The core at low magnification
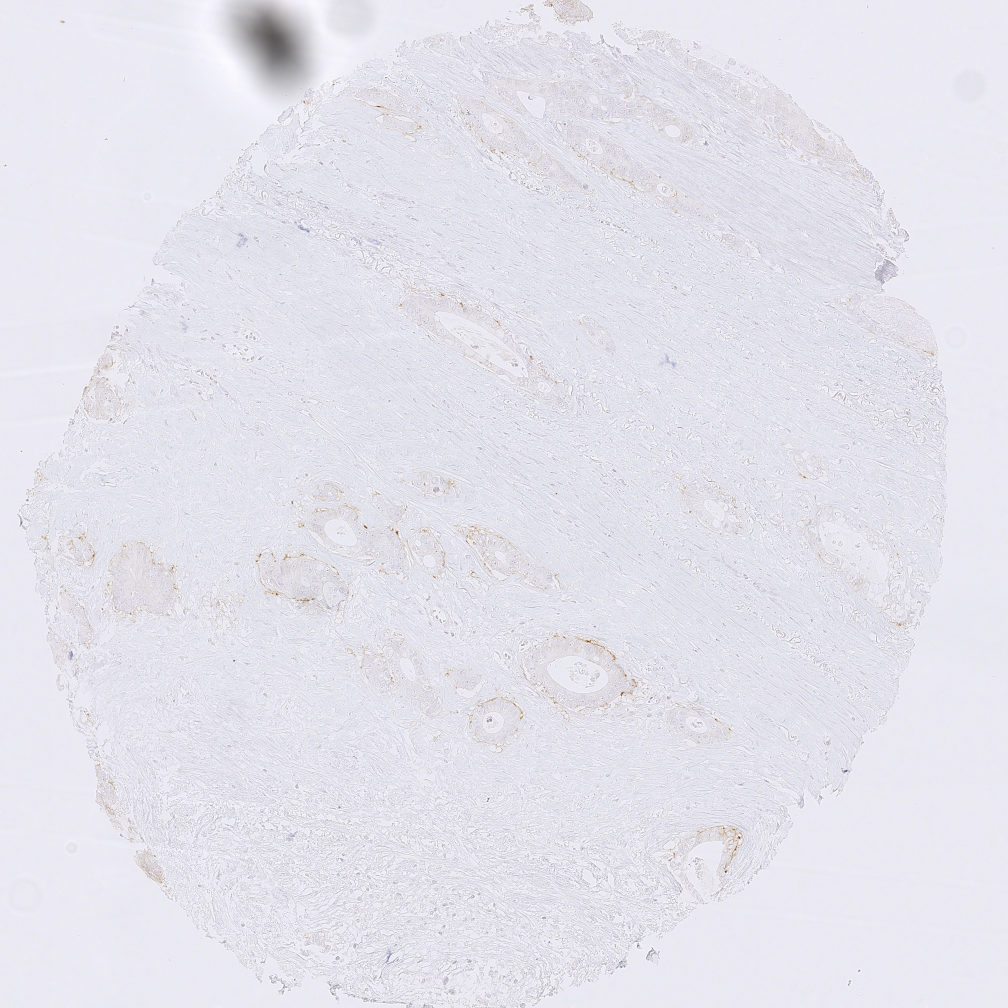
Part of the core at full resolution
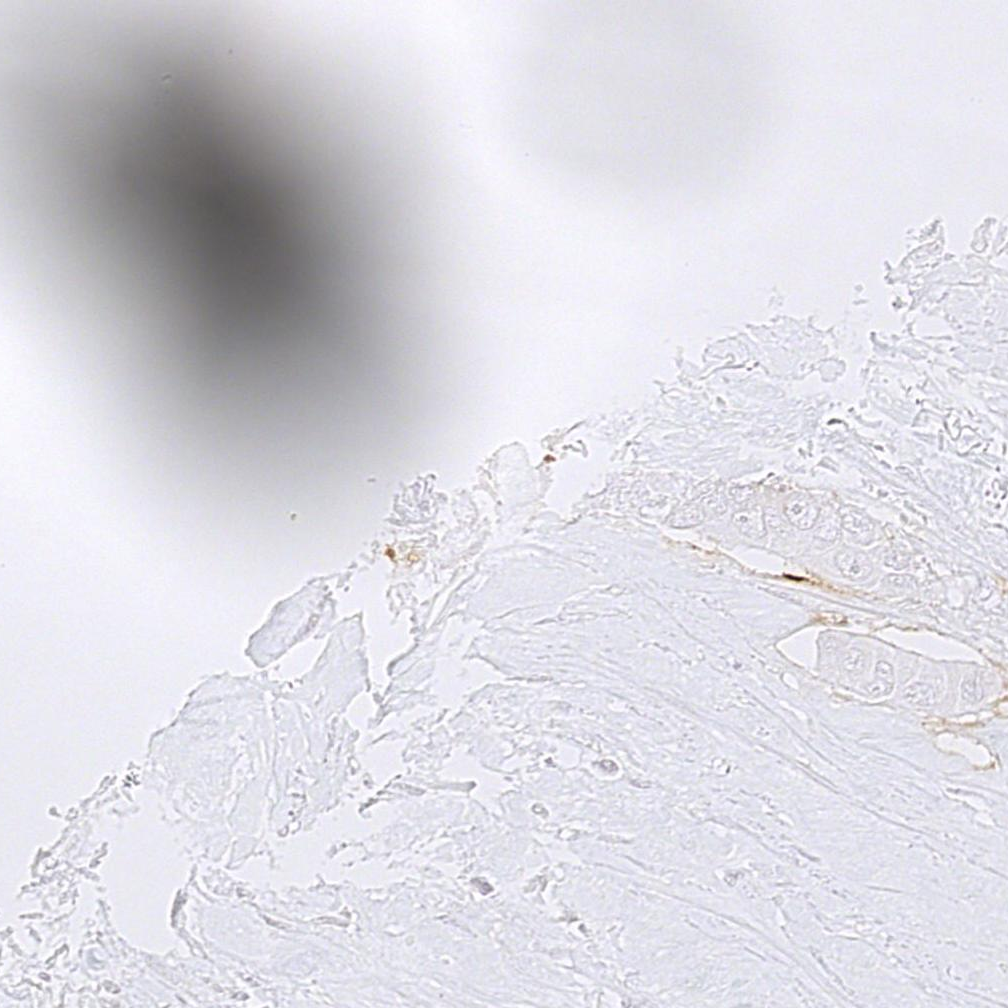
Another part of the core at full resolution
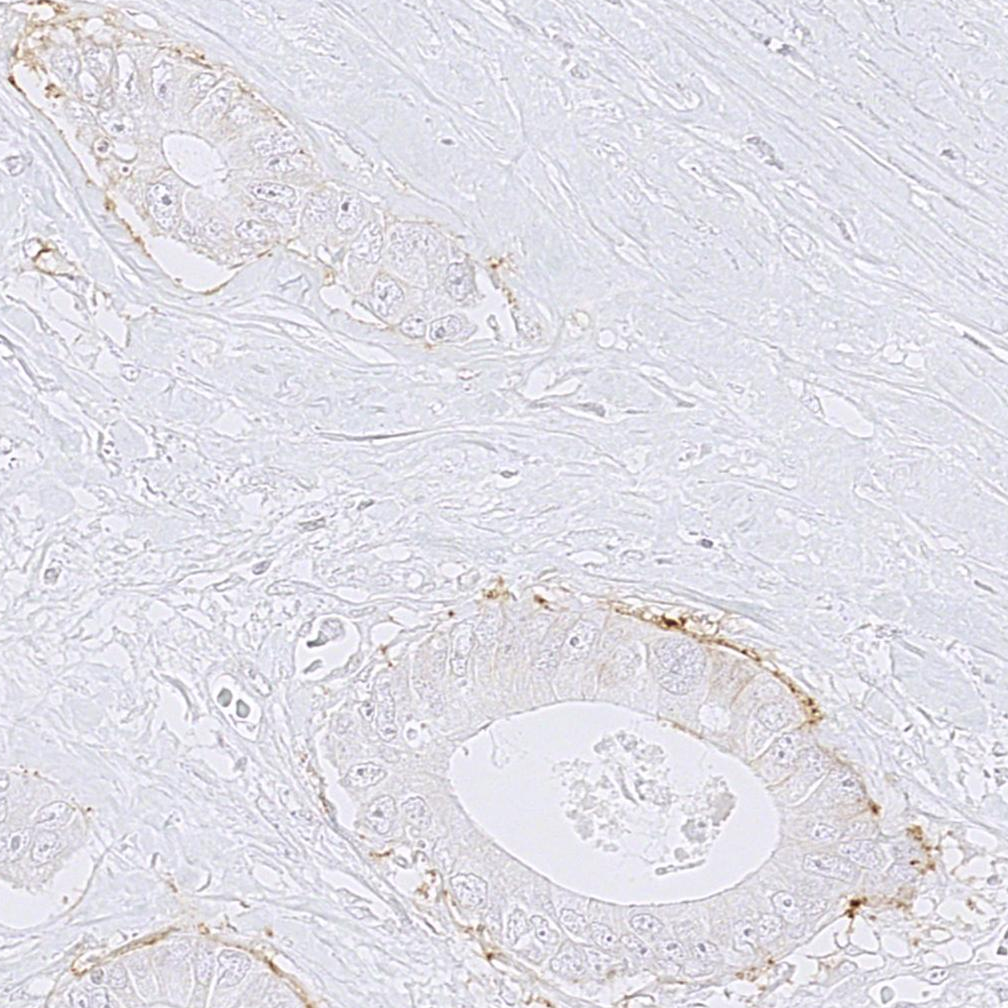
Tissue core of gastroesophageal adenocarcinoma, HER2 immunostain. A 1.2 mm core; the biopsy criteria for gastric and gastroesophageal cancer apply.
Negative for HER2 by immunohistochemistry (score 1+).